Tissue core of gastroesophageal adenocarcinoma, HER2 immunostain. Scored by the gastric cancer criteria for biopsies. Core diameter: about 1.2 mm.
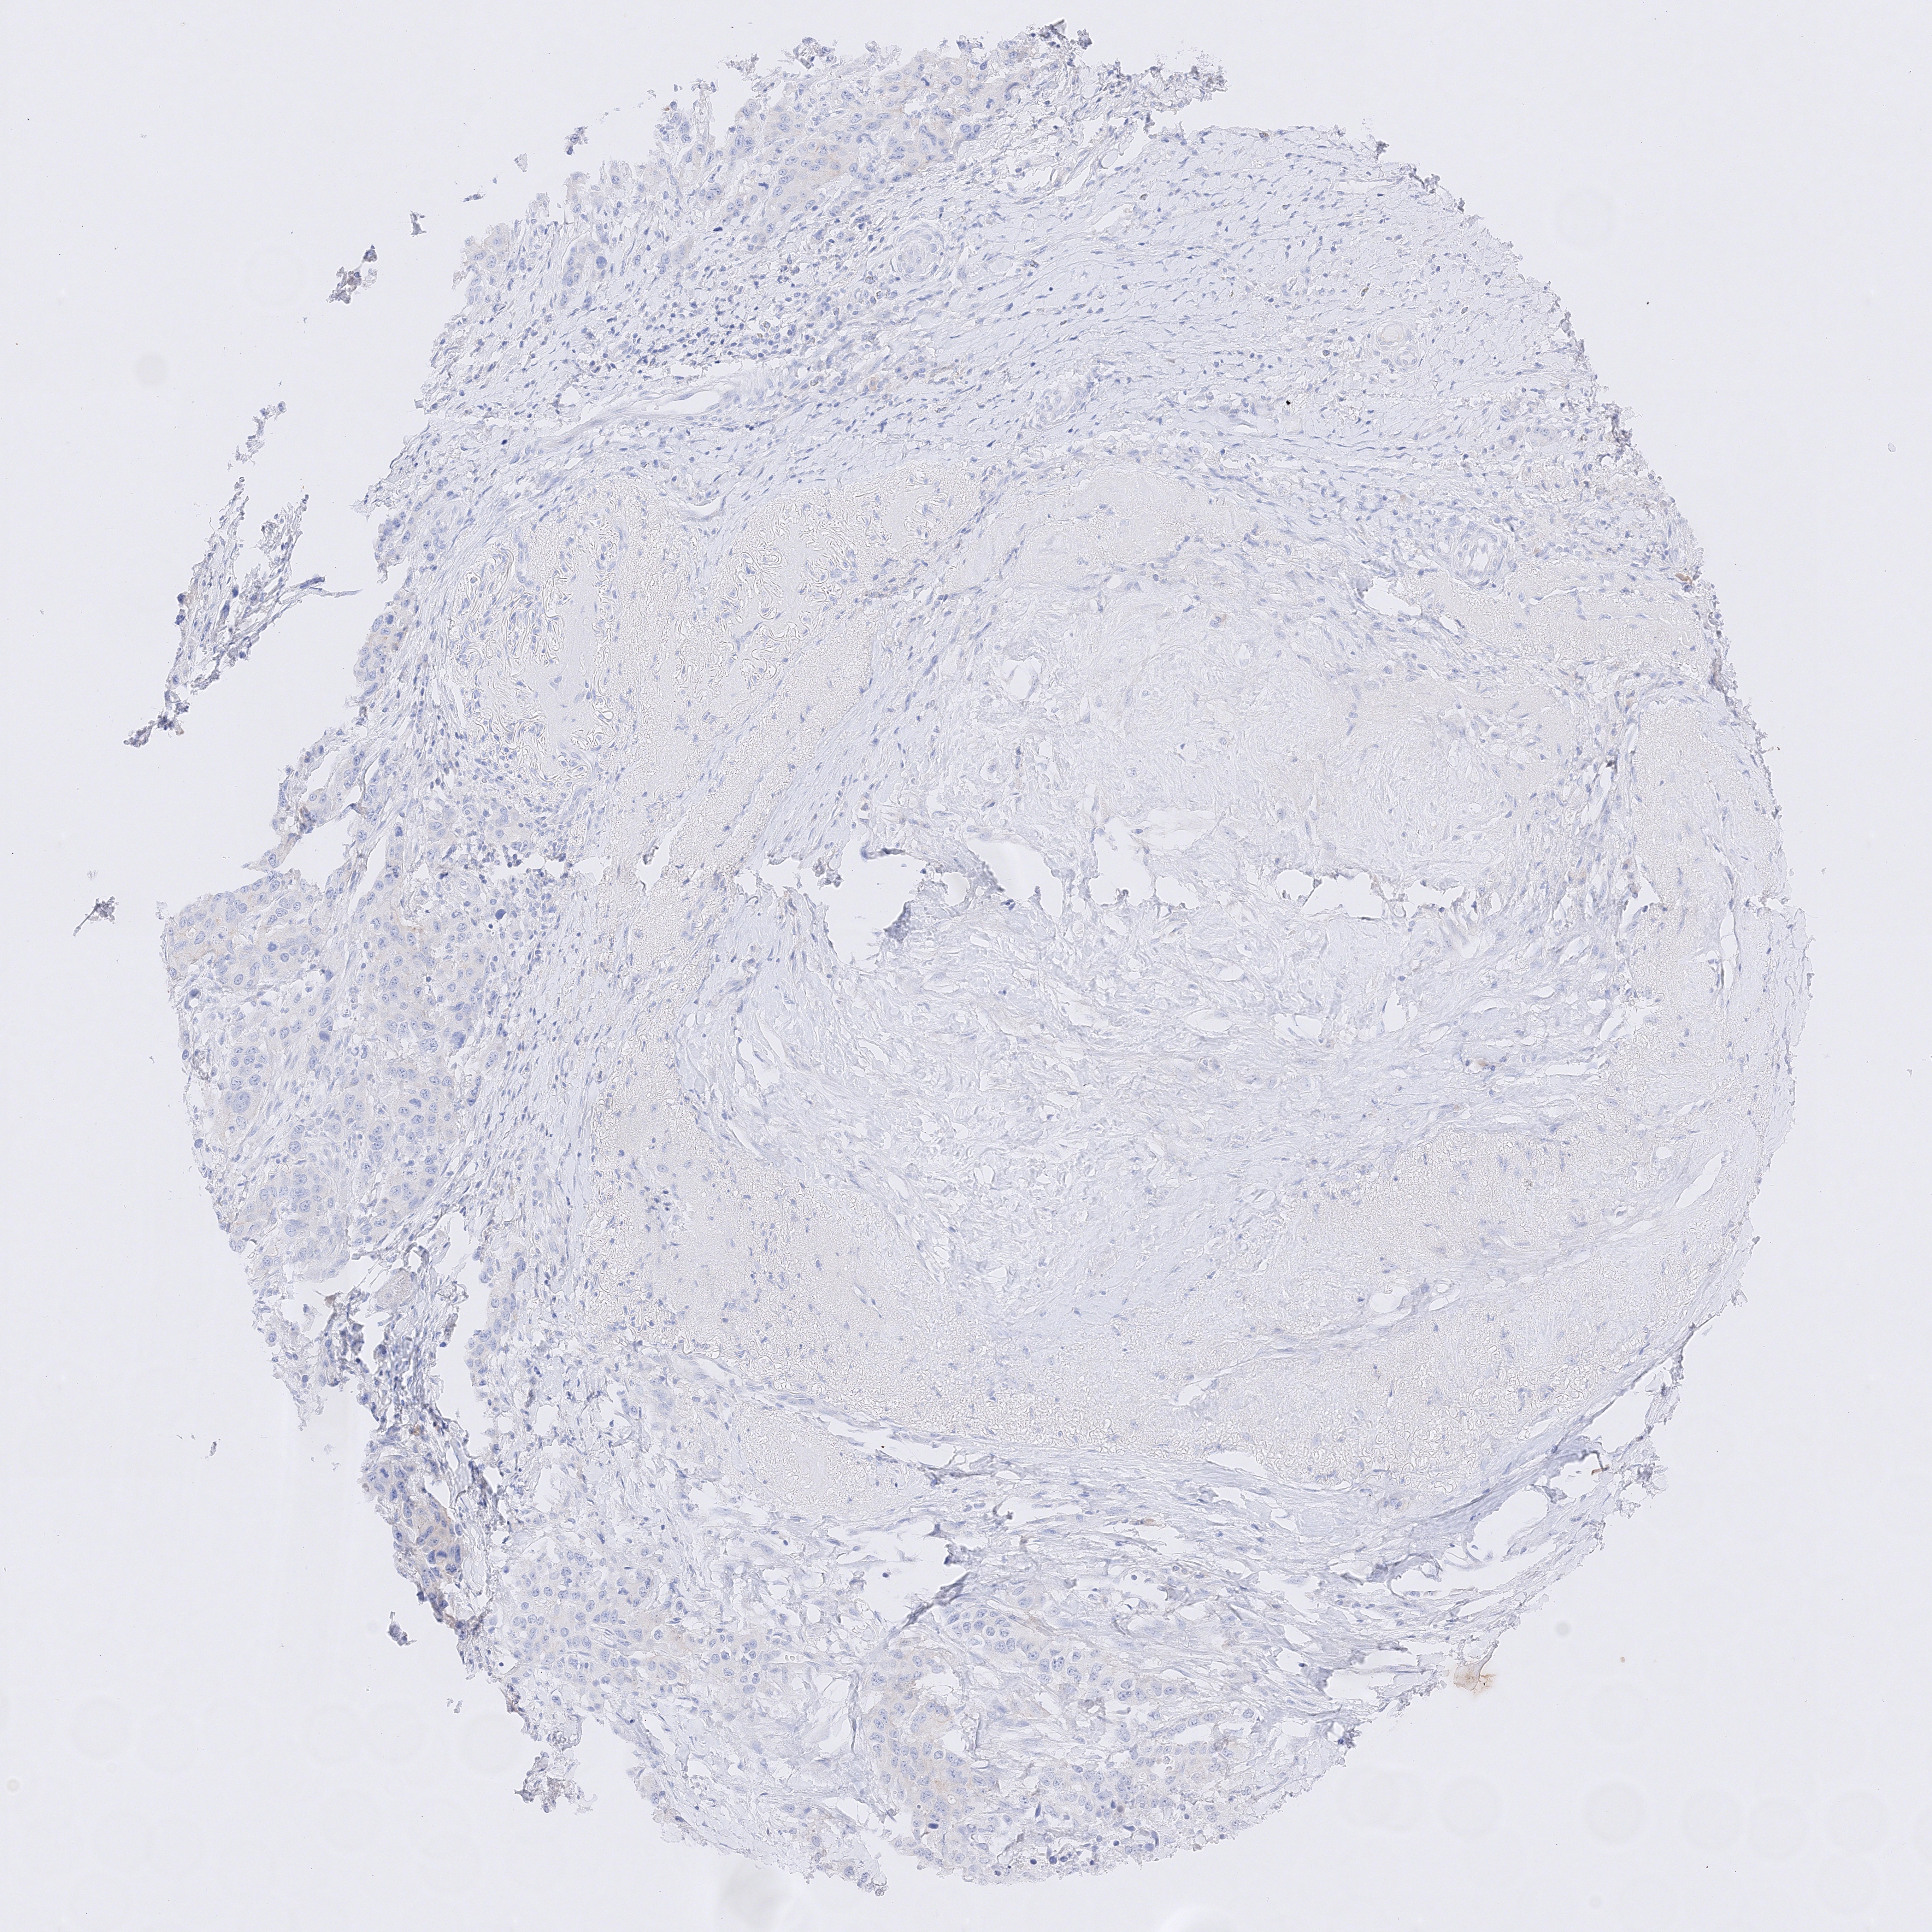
HER2 status: negative